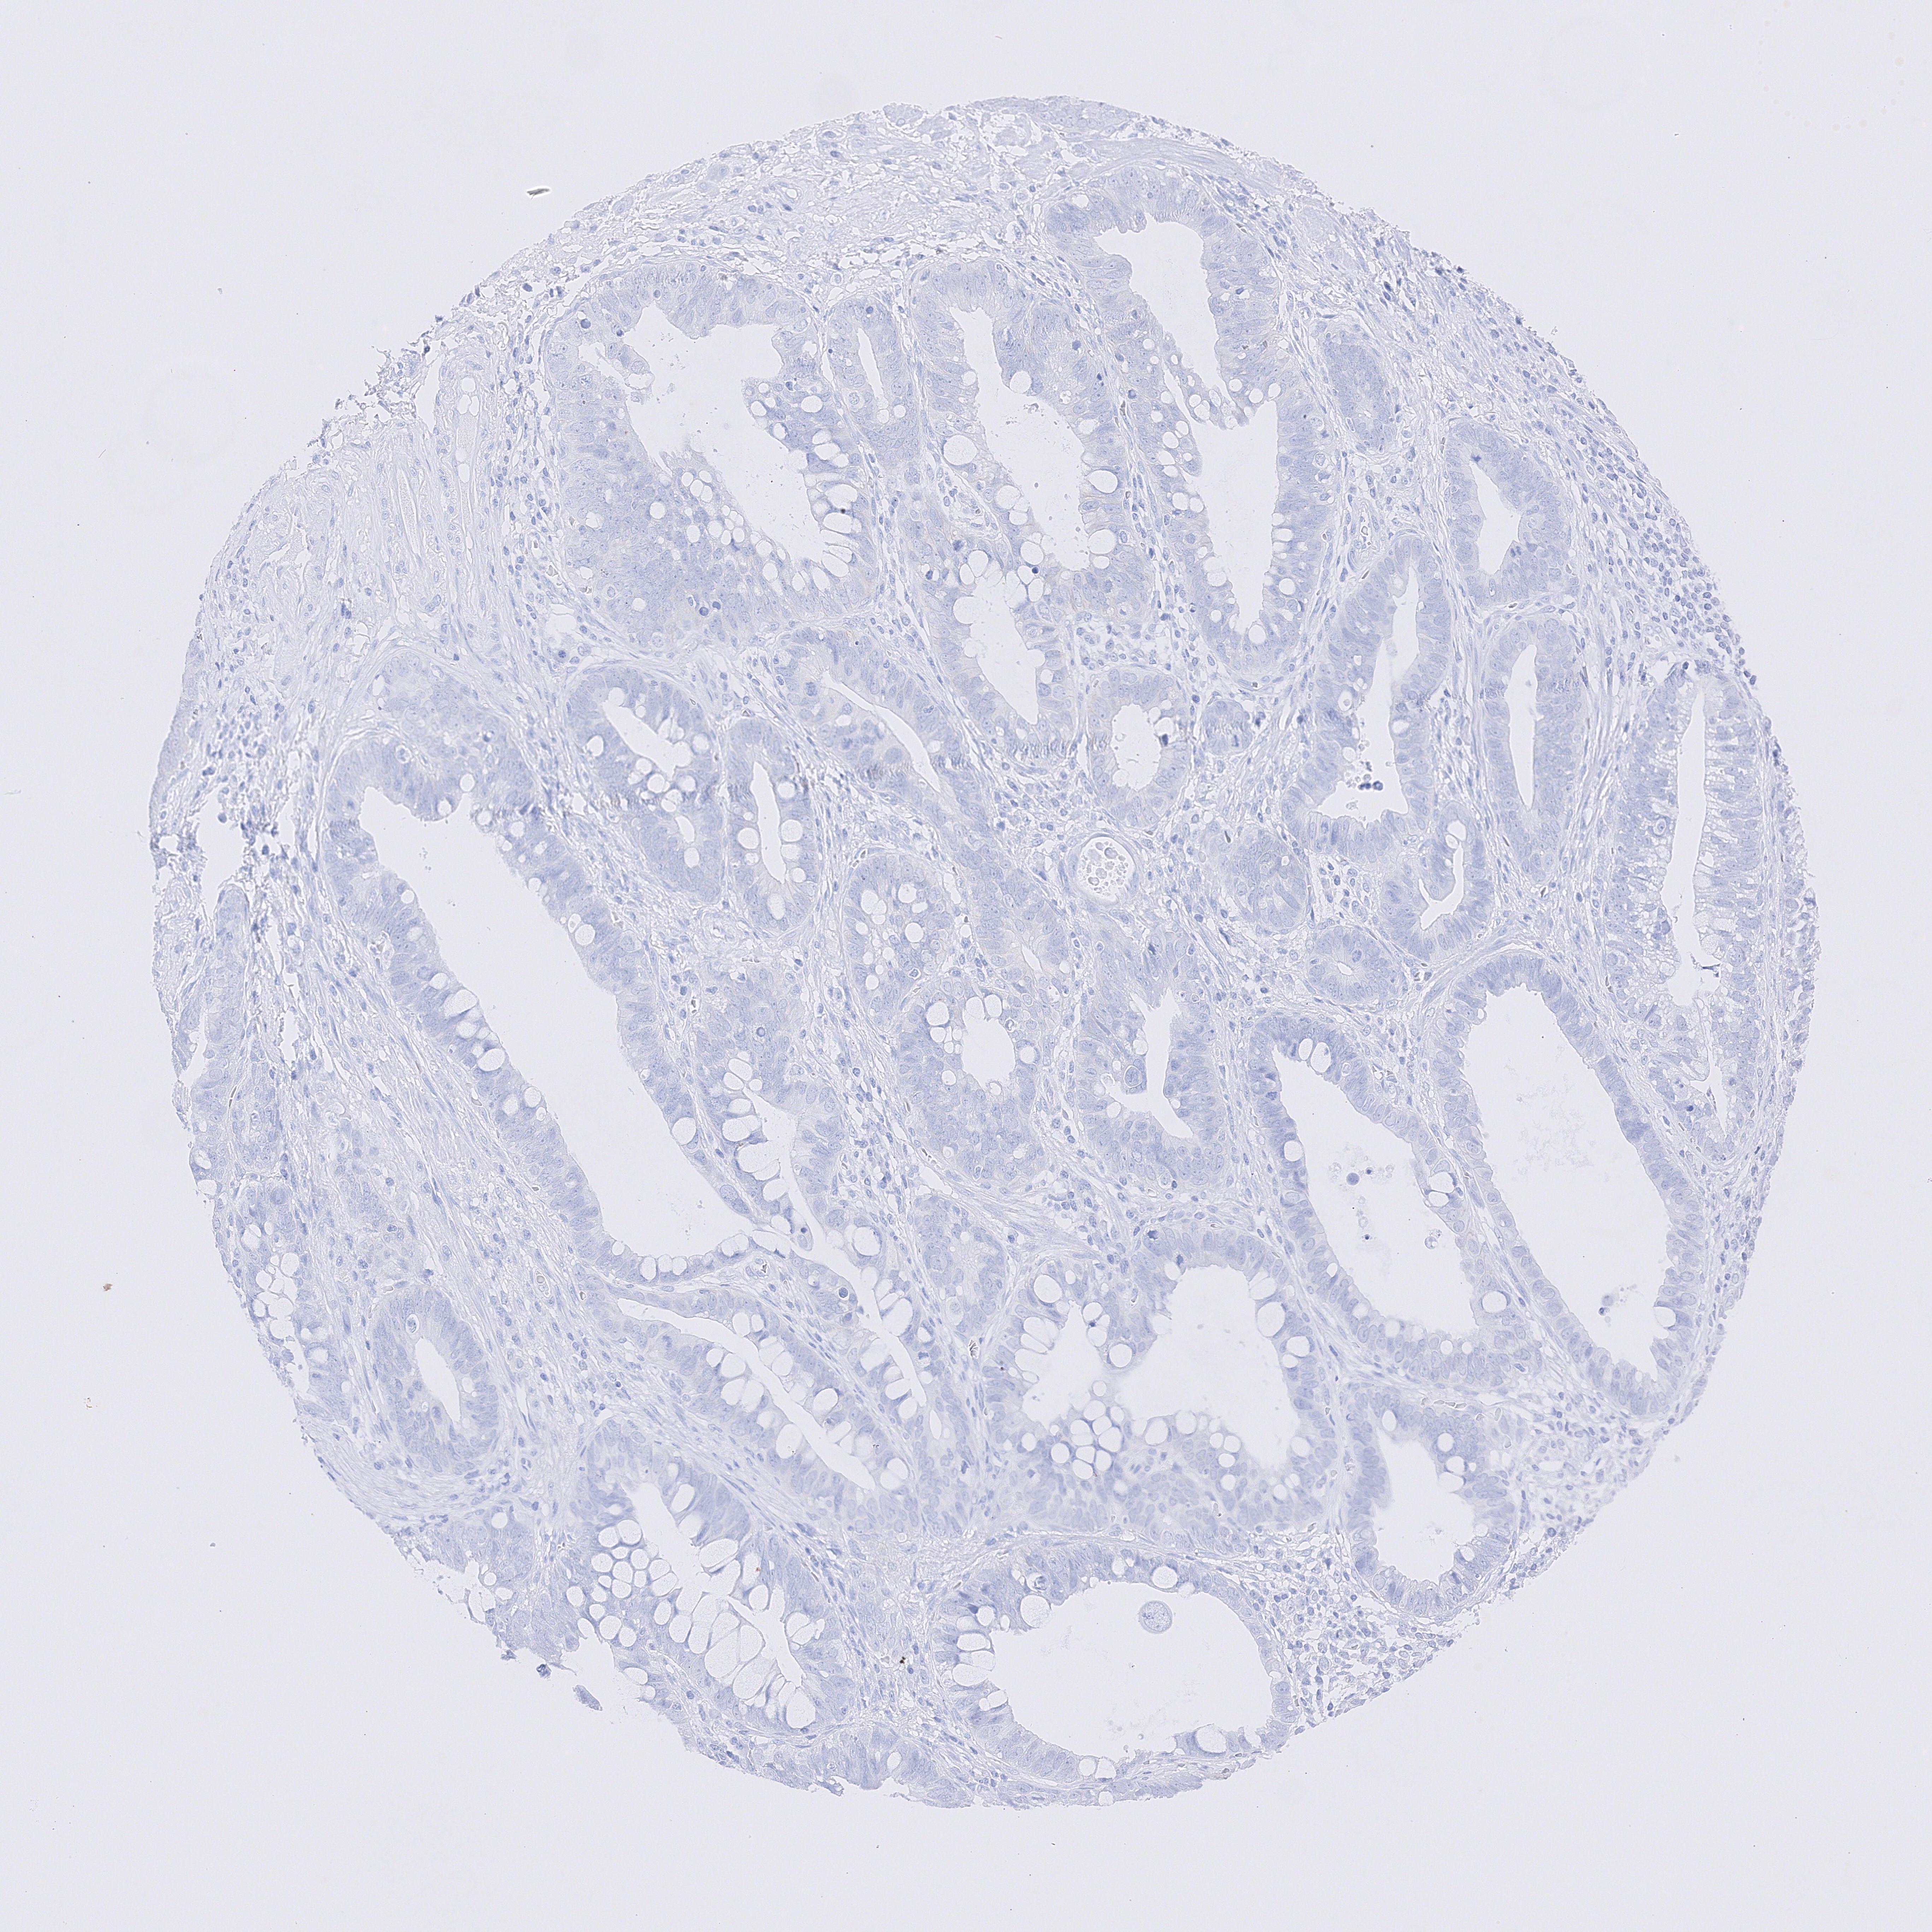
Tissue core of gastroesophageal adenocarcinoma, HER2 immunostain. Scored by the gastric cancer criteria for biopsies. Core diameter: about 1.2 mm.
IHC score: 0
Interpretation: negative